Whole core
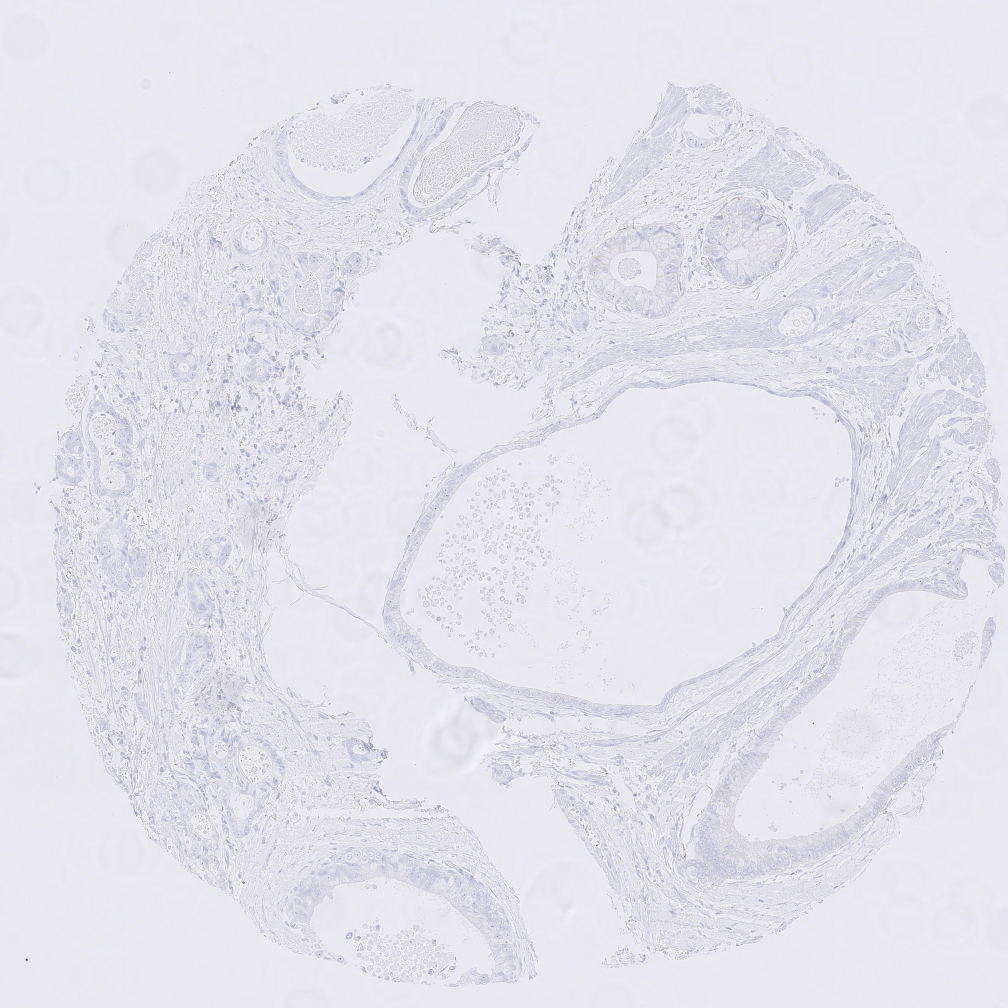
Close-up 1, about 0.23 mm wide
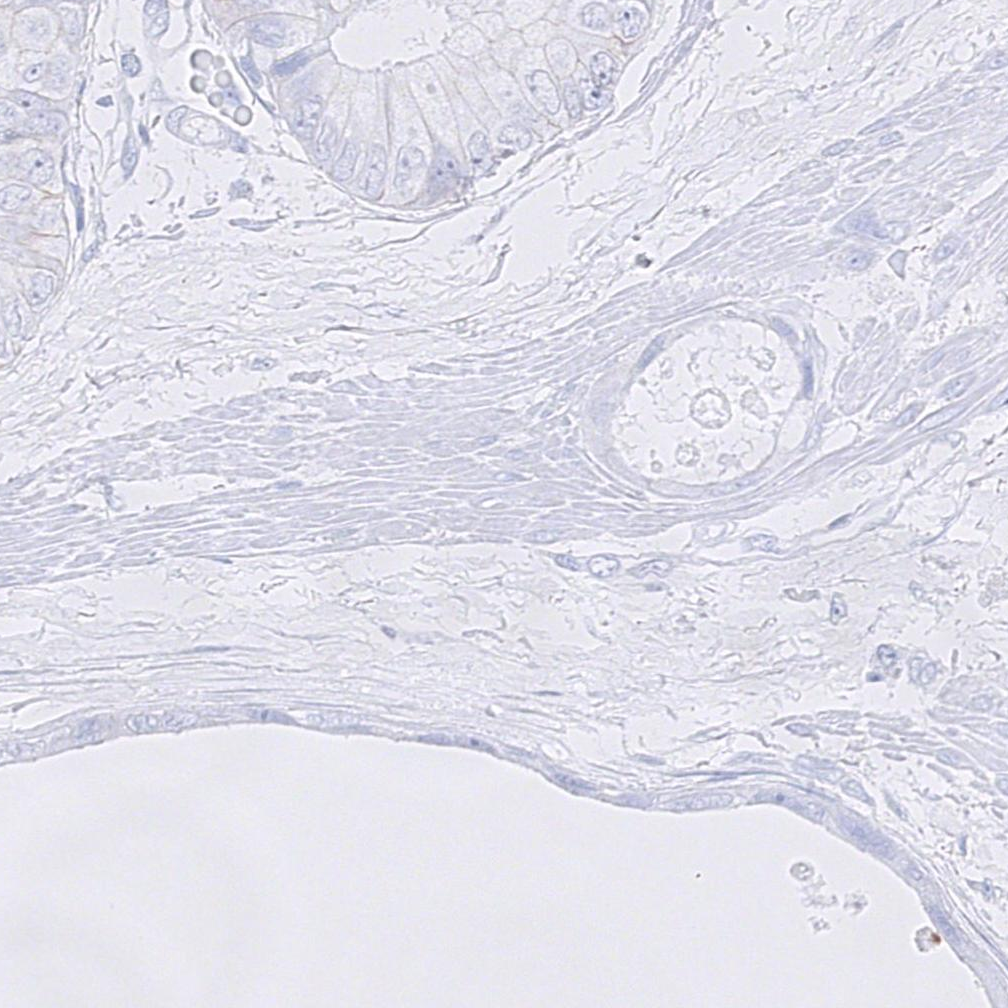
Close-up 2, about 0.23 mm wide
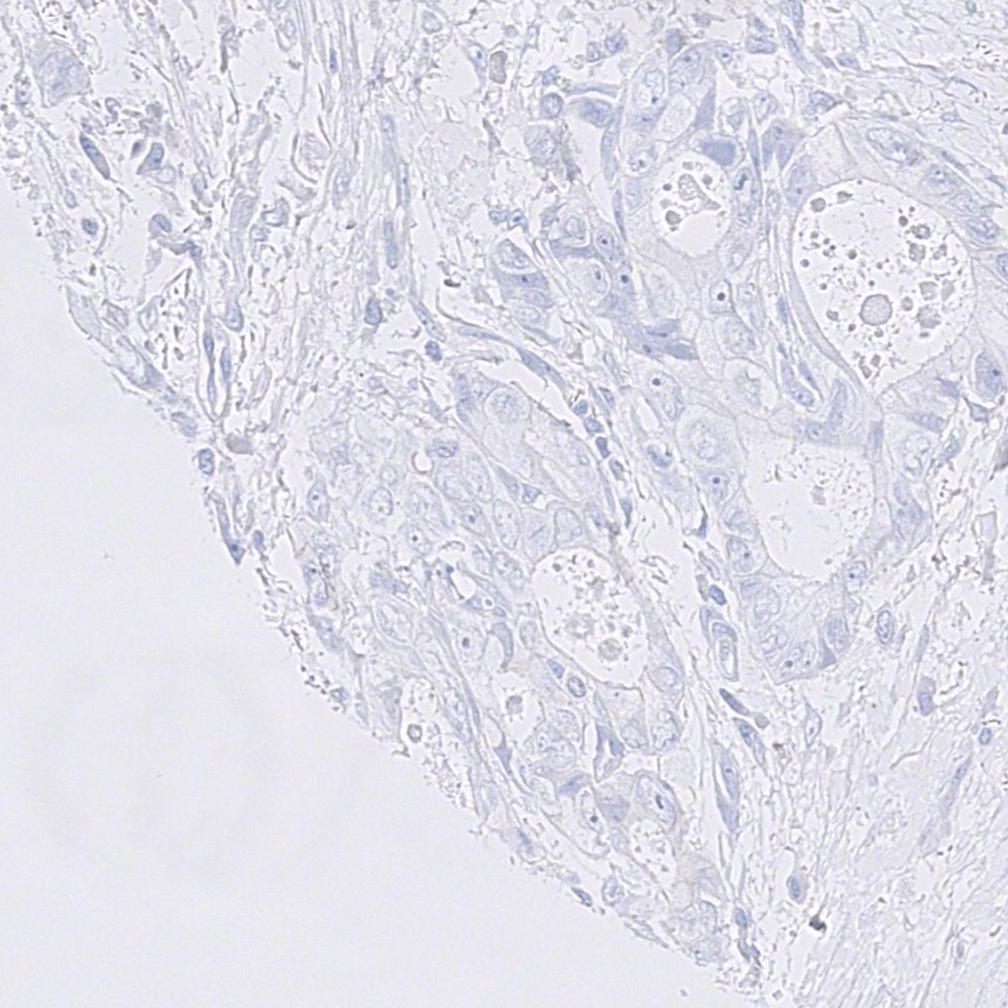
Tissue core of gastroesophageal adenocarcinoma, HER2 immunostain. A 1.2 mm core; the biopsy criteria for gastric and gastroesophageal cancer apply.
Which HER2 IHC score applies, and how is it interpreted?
IHC score 0, negative.